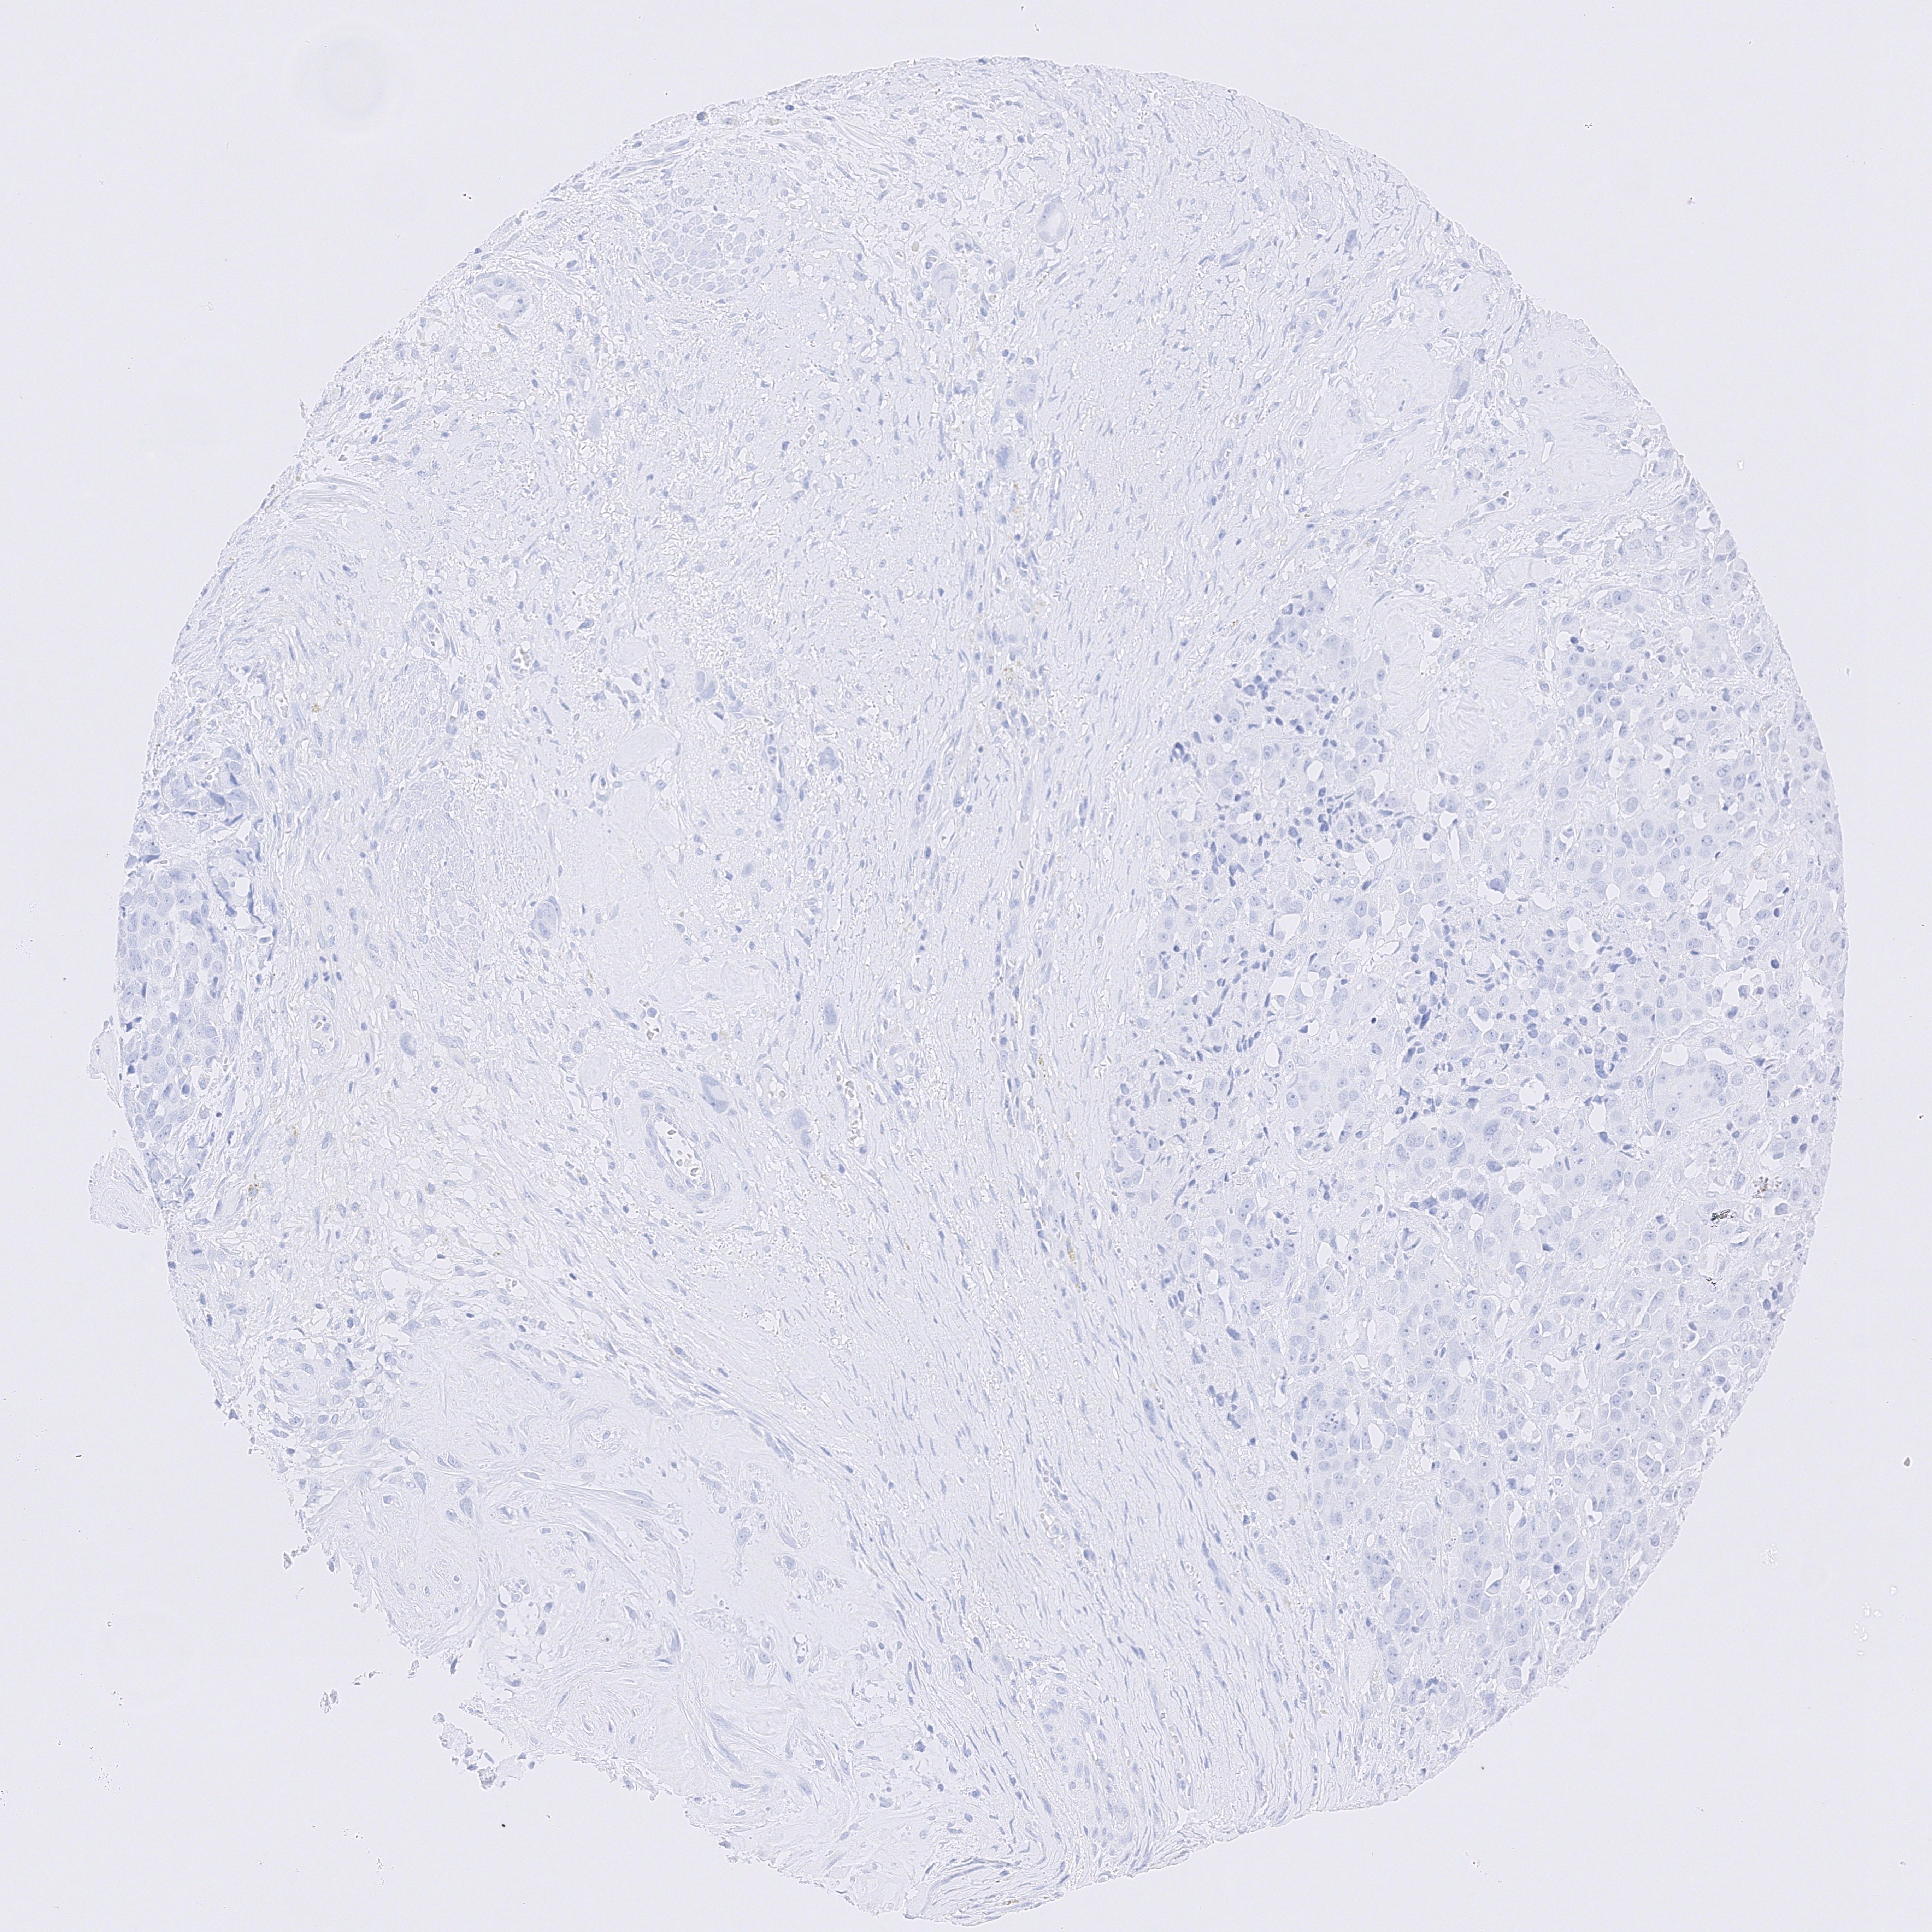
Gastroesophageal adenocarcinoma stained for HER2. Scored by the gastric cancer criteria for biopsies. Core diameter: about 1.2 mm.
{"her2_score": "0", "interpretation": "negative"}